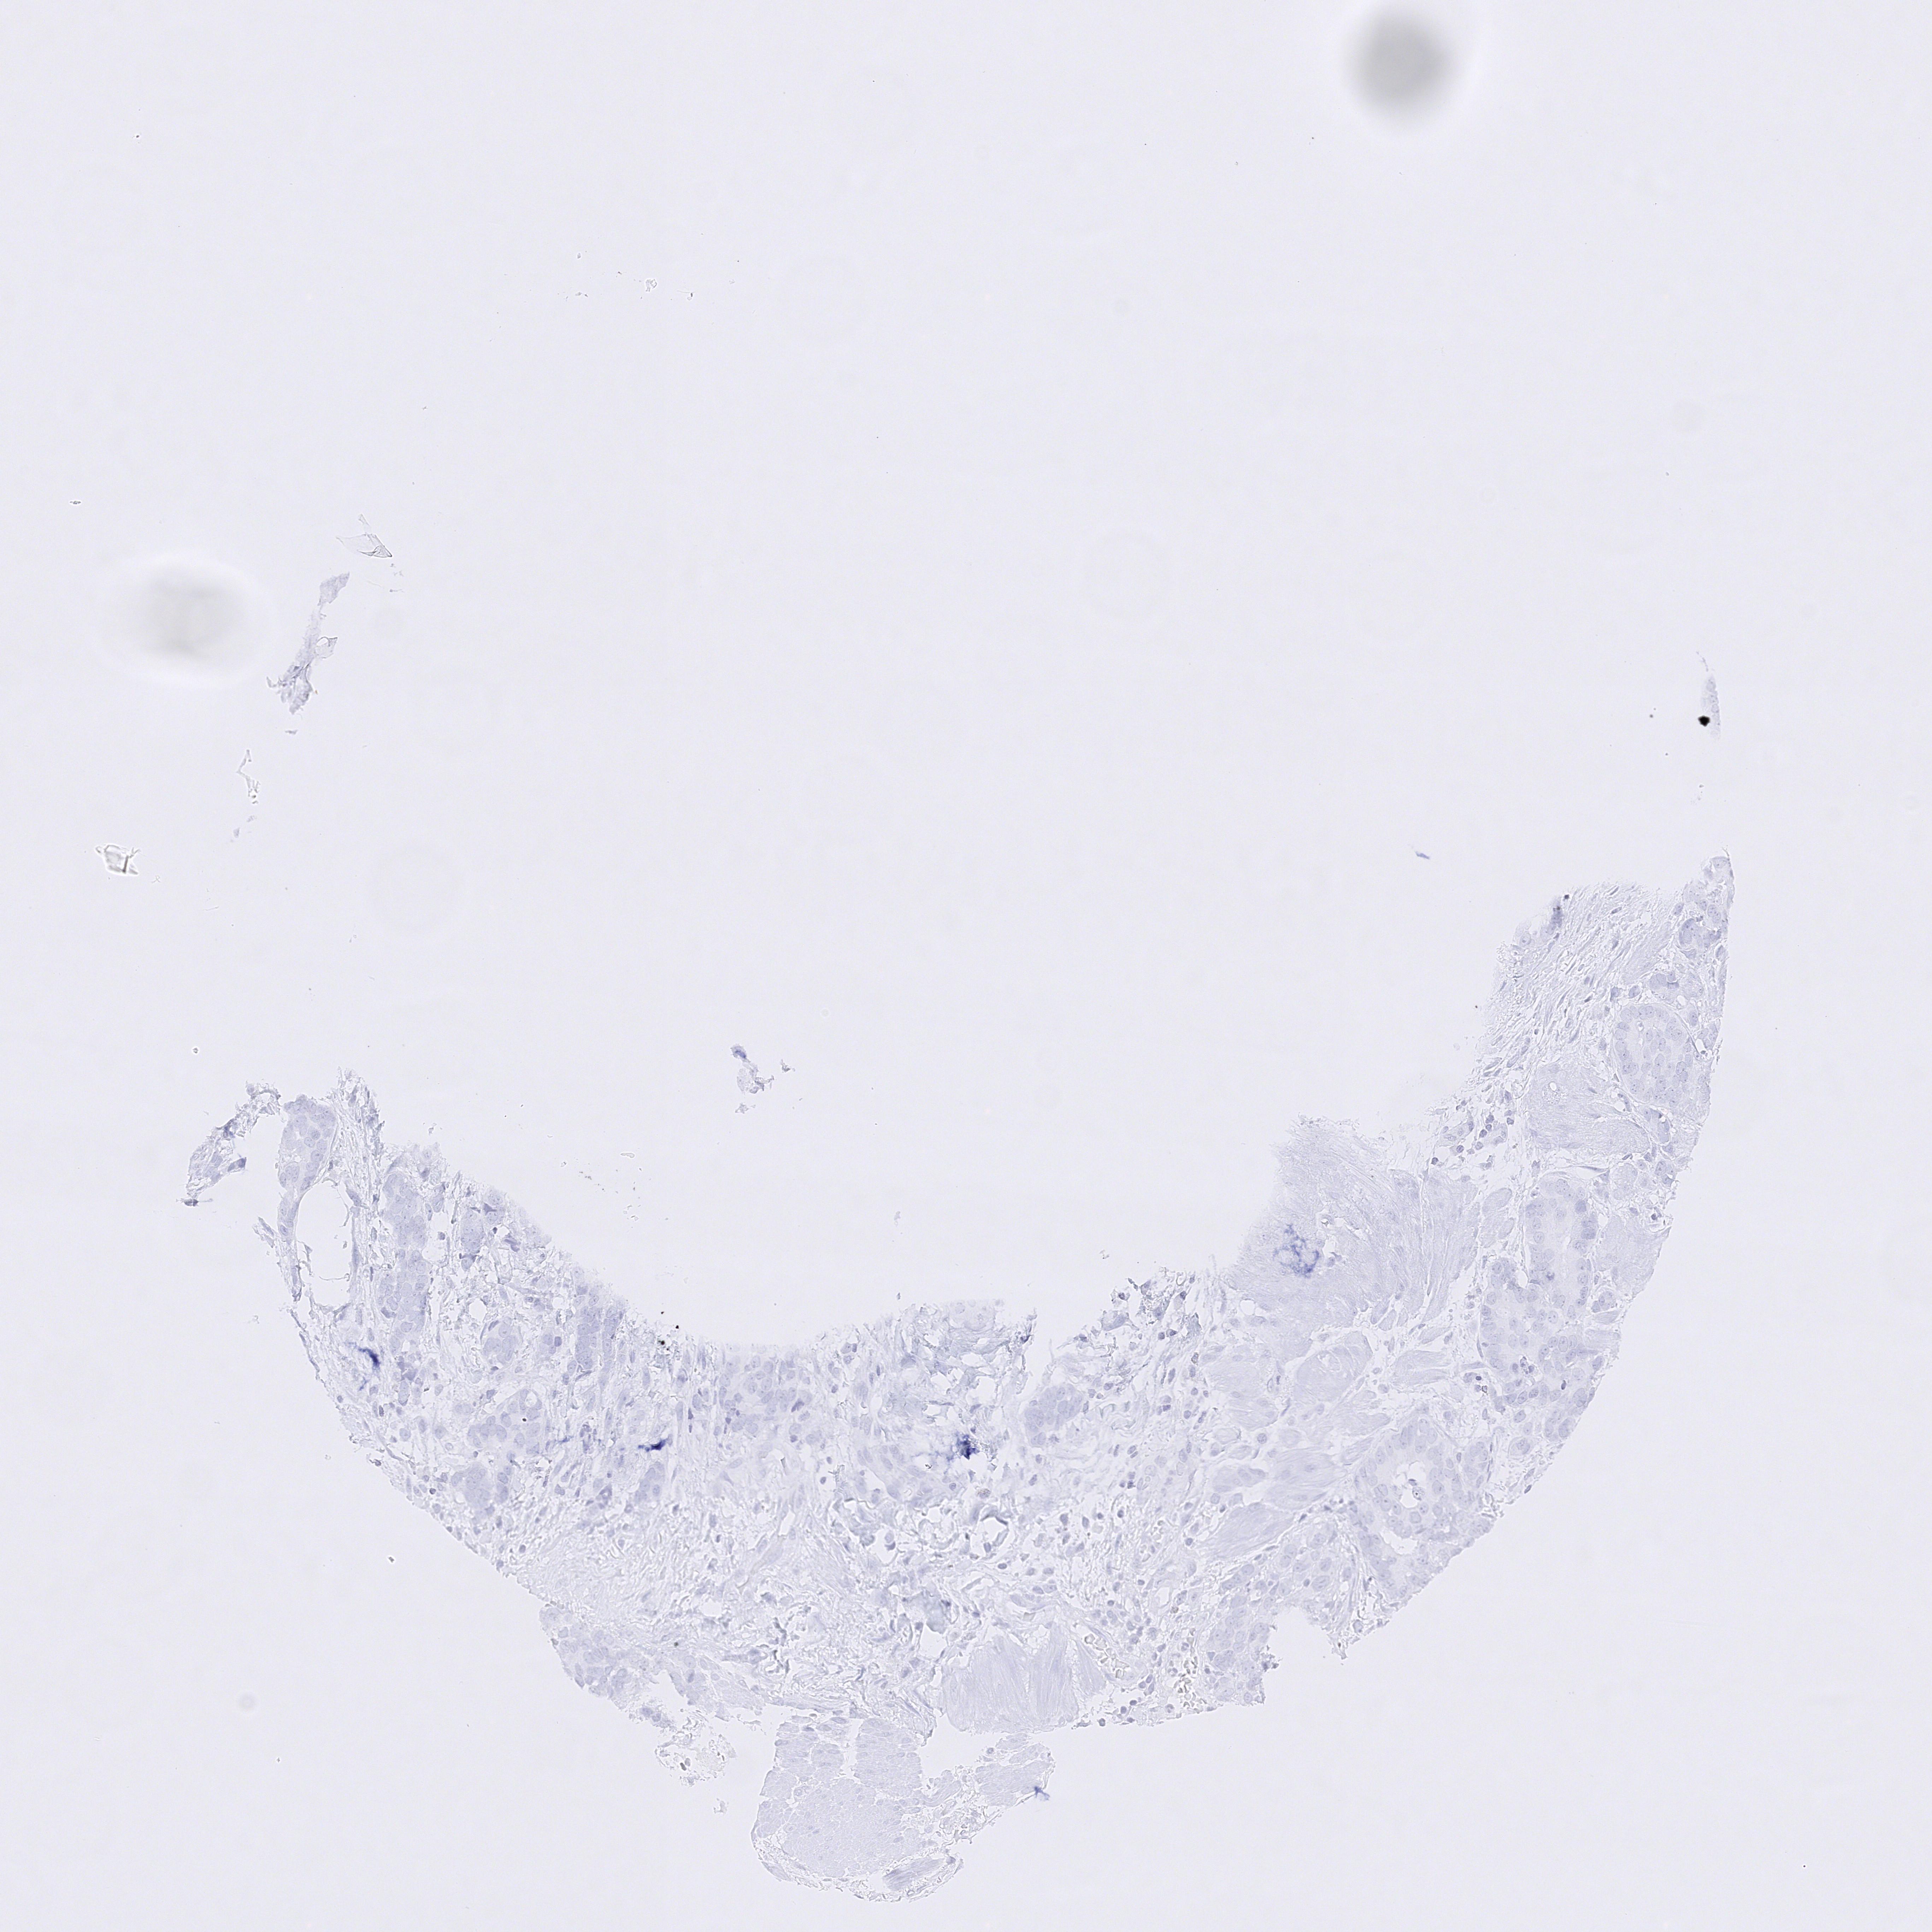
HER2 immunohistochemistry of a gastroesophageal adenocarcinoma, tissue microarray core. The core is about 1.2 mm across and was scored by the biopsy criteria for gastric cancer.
HER2 IHC score: 0
Interpretation: negative